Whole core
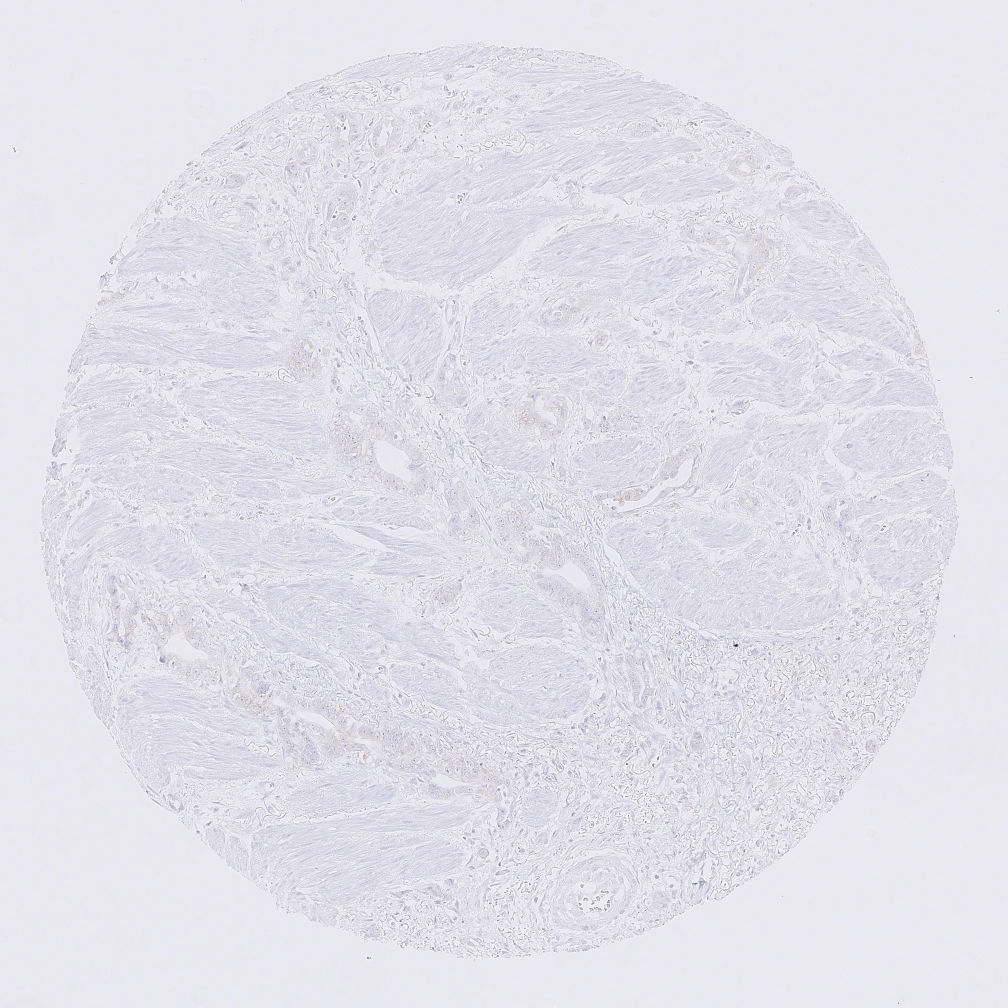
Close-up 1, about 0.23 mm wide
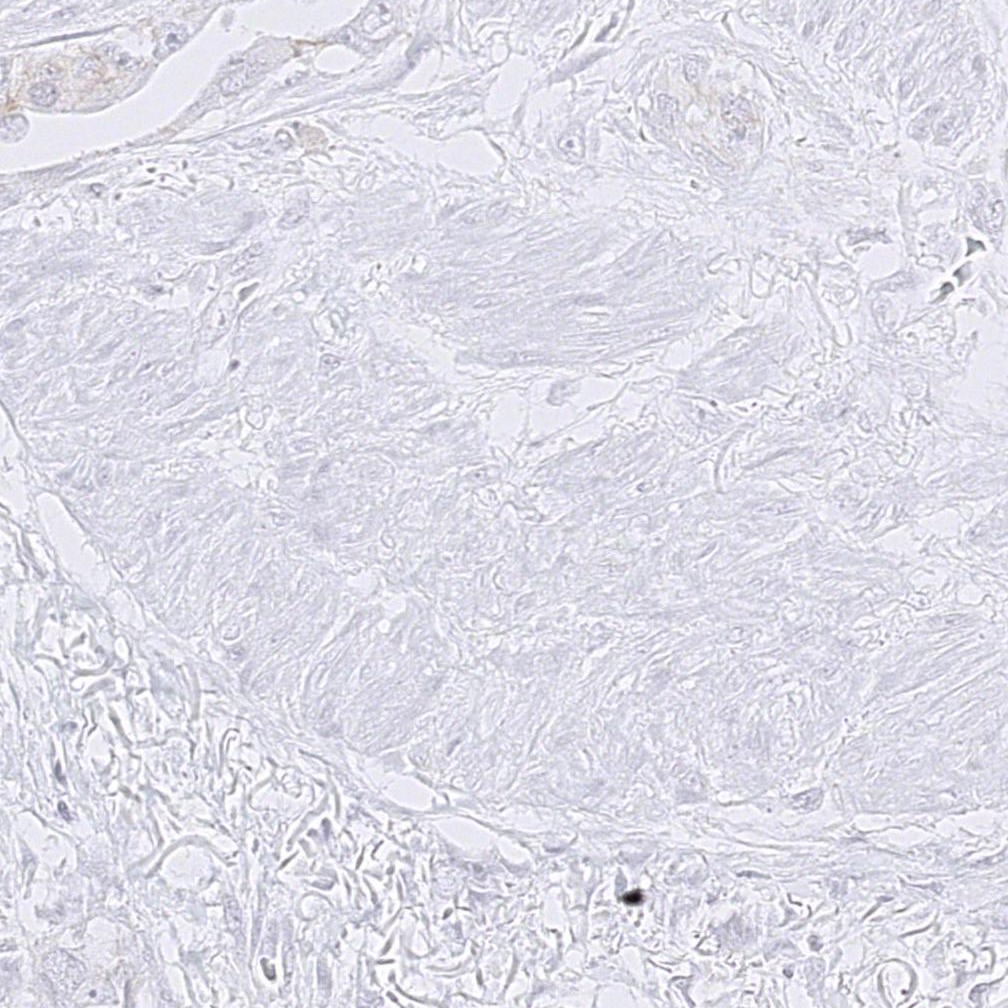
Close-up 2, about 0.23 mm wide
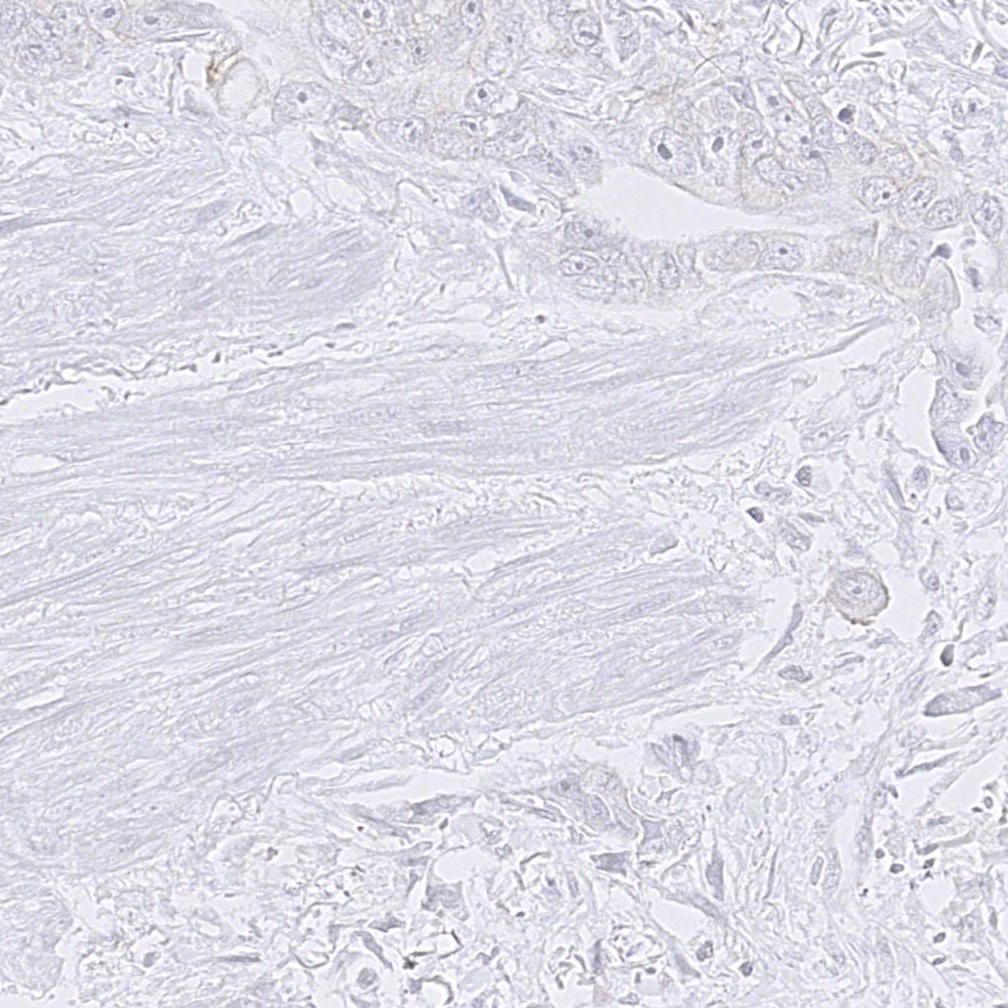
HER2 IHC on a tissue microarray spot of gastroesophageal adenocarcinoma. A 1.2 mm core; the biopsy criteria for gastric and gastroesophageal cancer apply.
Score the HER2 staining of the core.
IHC score 0, negative.